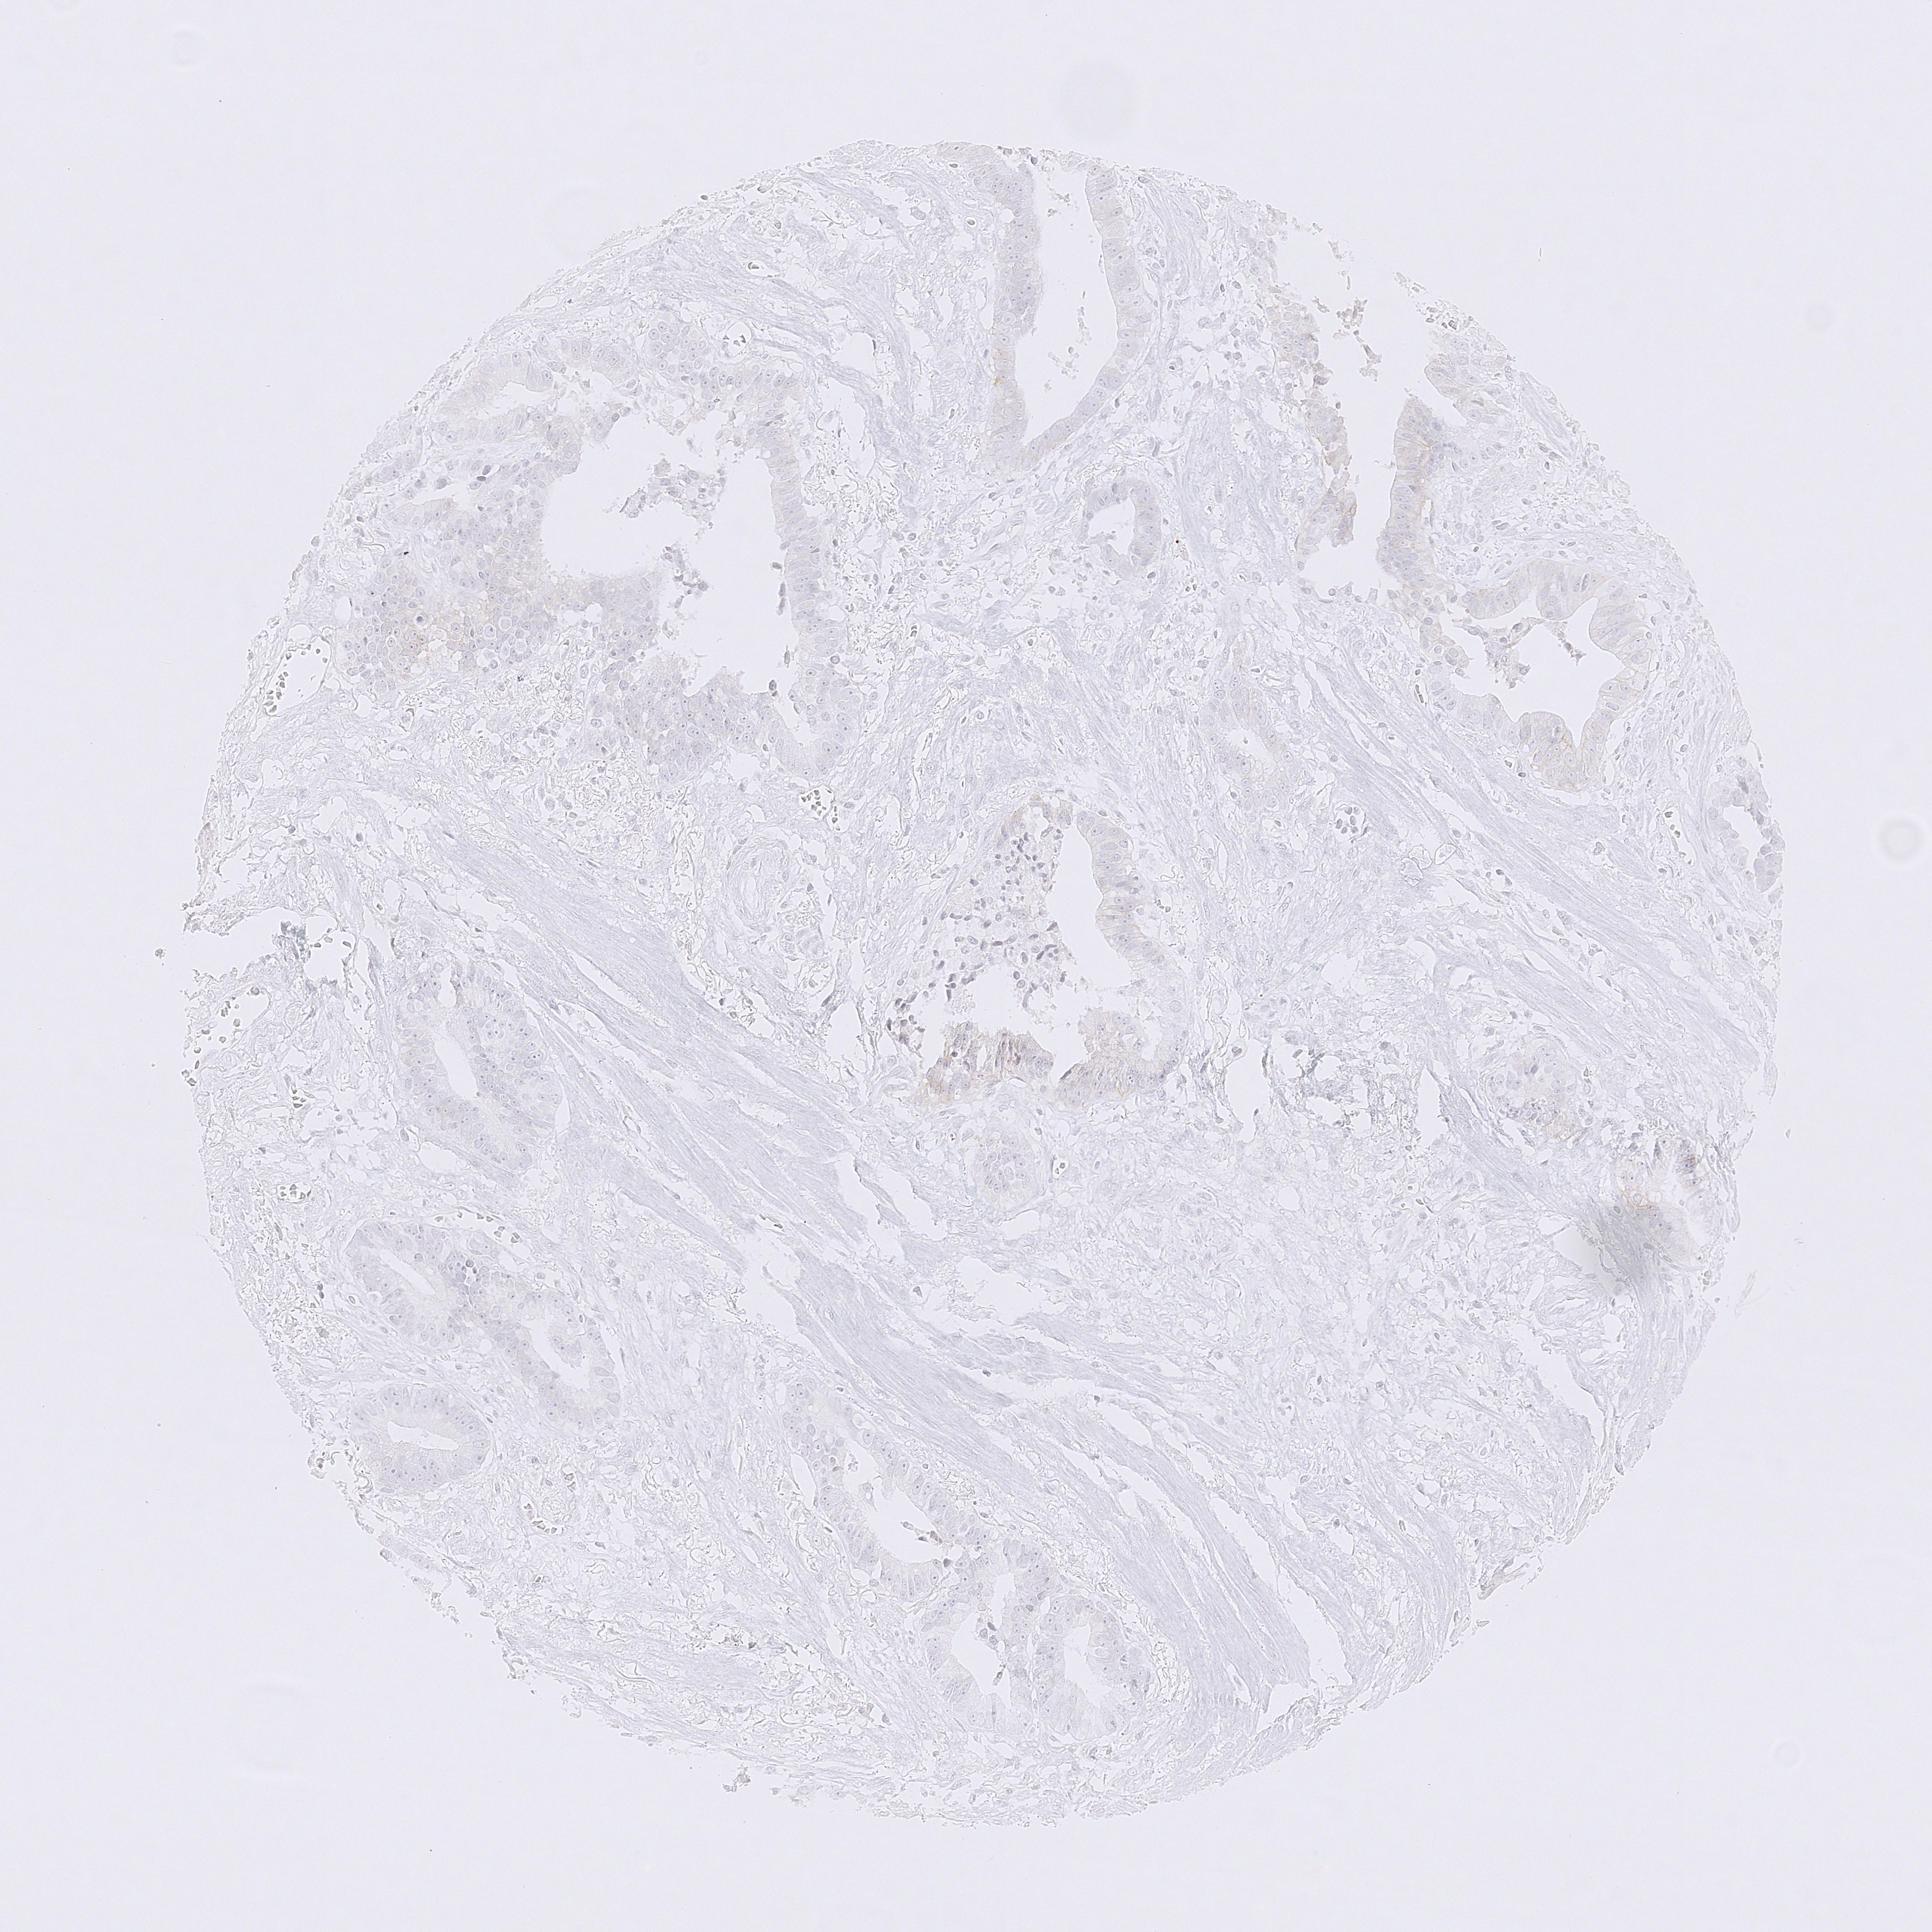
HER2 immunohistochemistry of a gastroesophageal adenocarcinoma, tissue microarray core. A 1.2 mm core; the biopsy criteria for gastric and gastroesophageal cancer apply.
{"her2_score": "0", "interpretation": "negative"}